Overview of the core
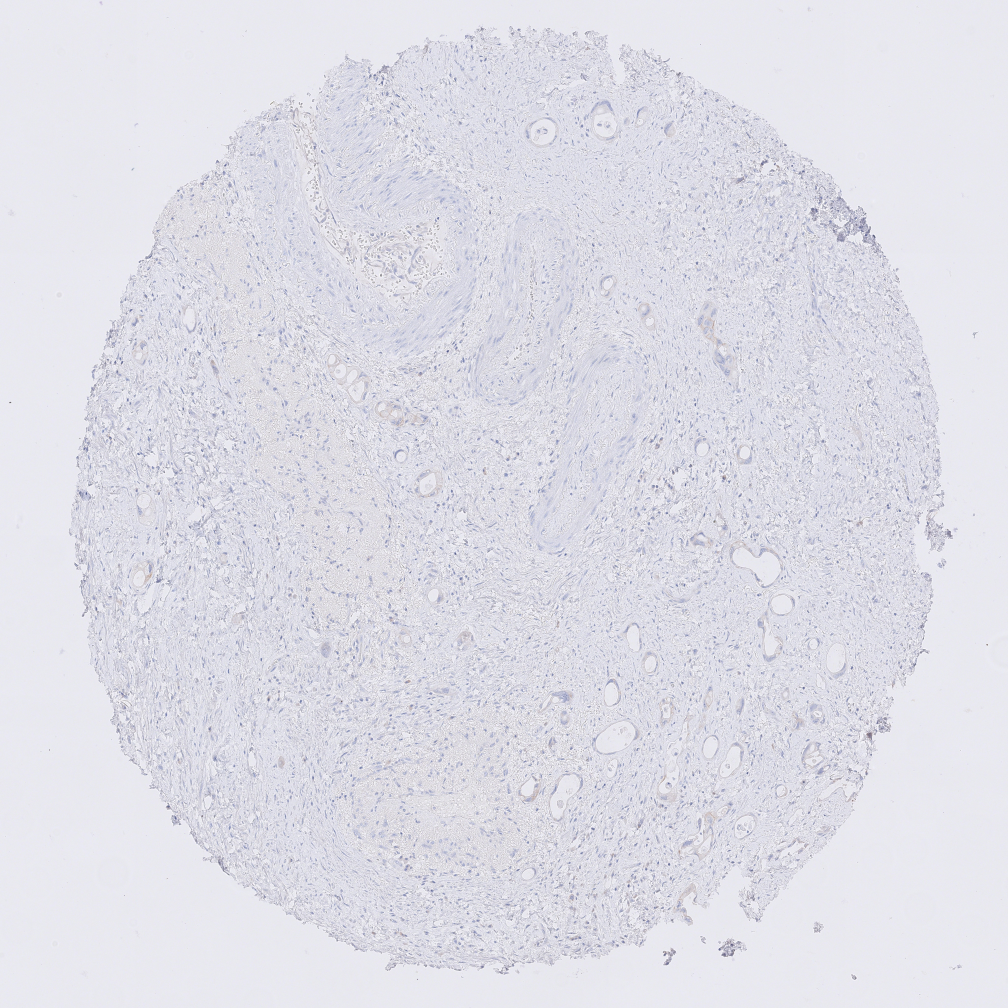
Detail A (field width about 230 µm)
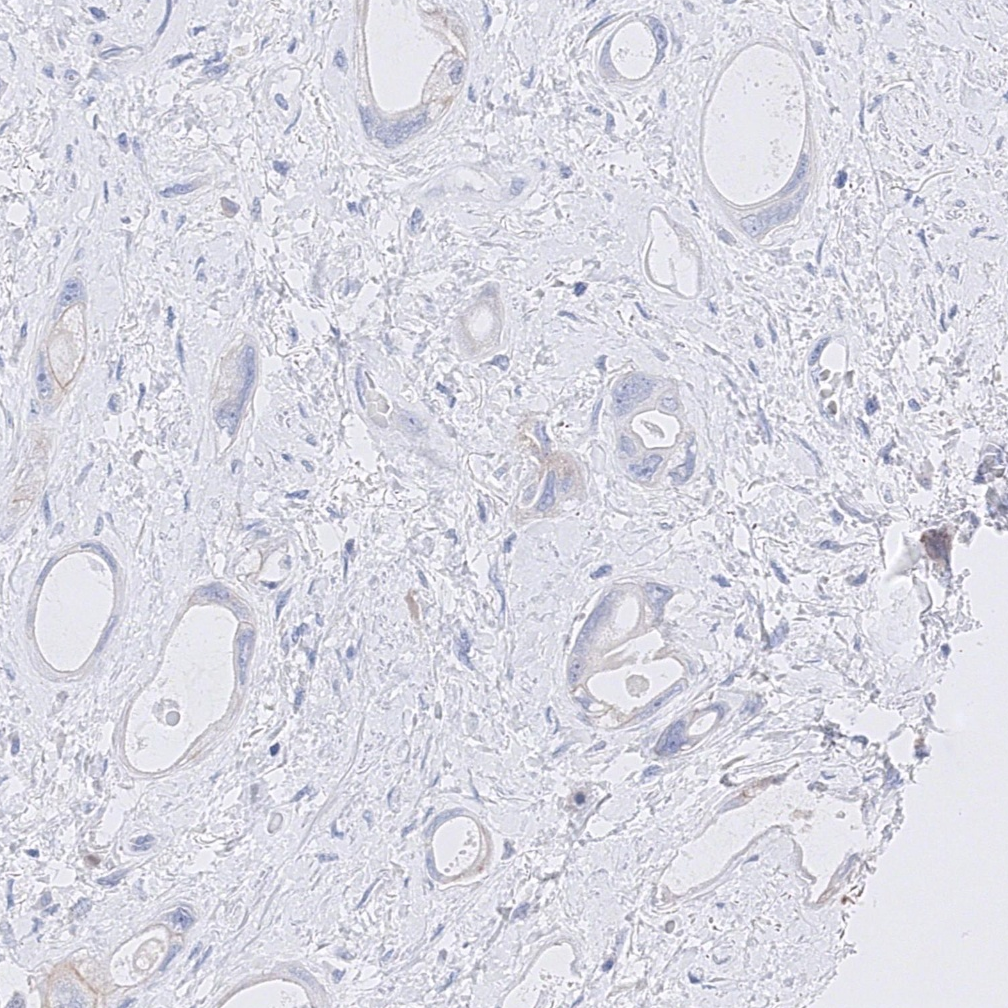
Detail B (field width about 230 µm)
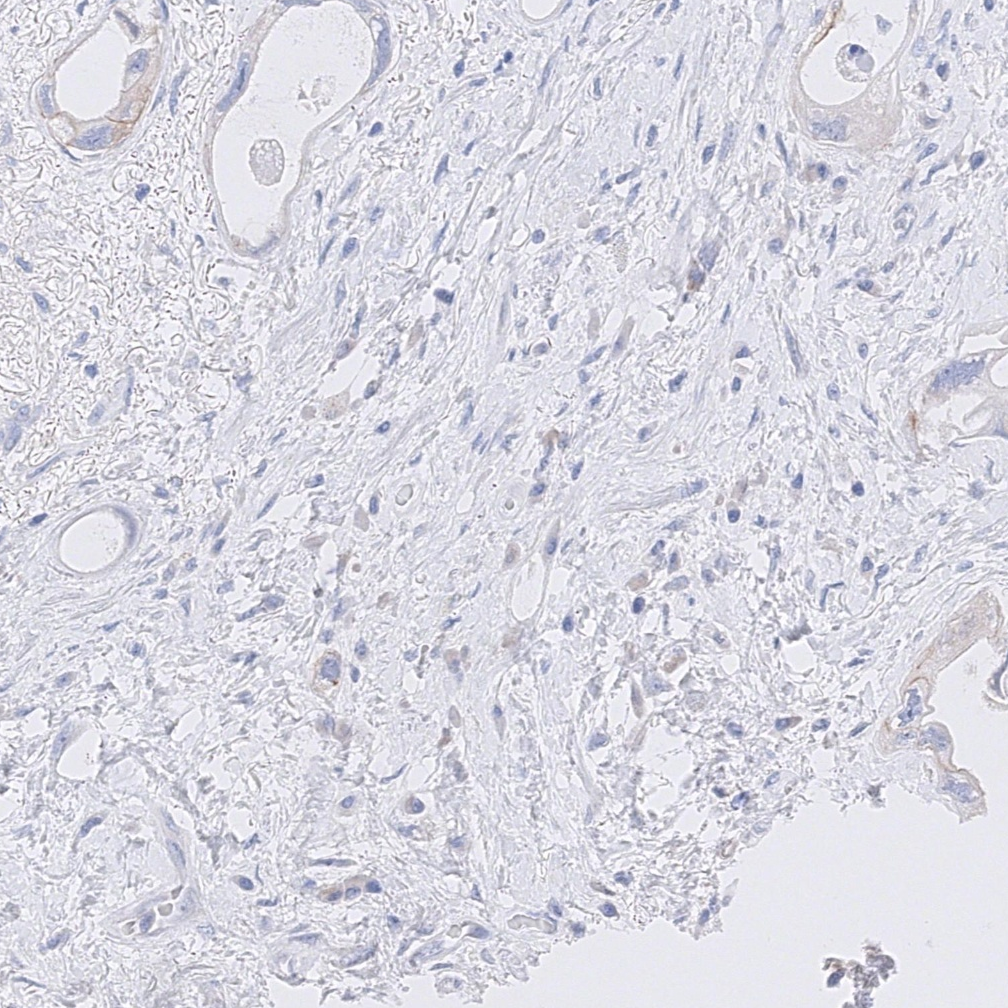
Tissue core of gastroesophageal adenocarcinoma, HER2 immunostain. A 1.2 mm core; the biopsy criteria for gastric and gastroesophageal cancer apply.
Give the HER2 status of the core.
This core's HER2 status is negative.